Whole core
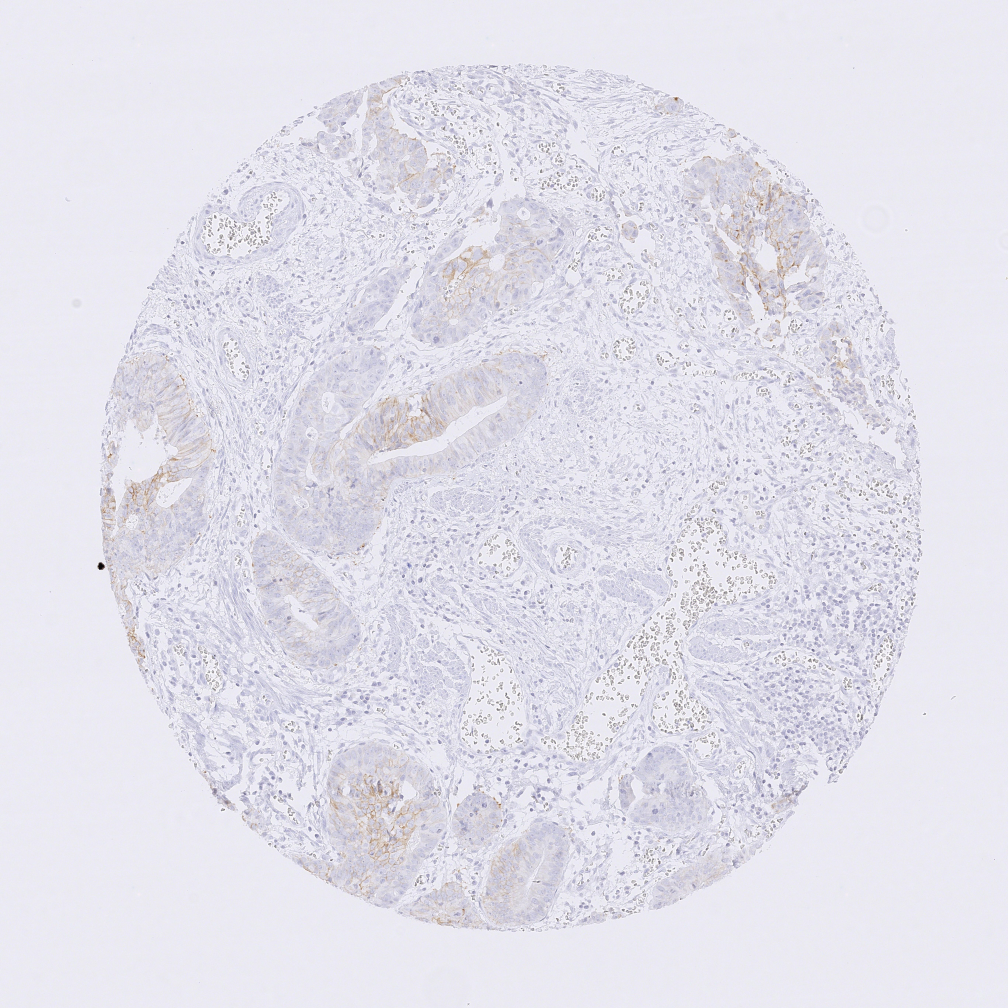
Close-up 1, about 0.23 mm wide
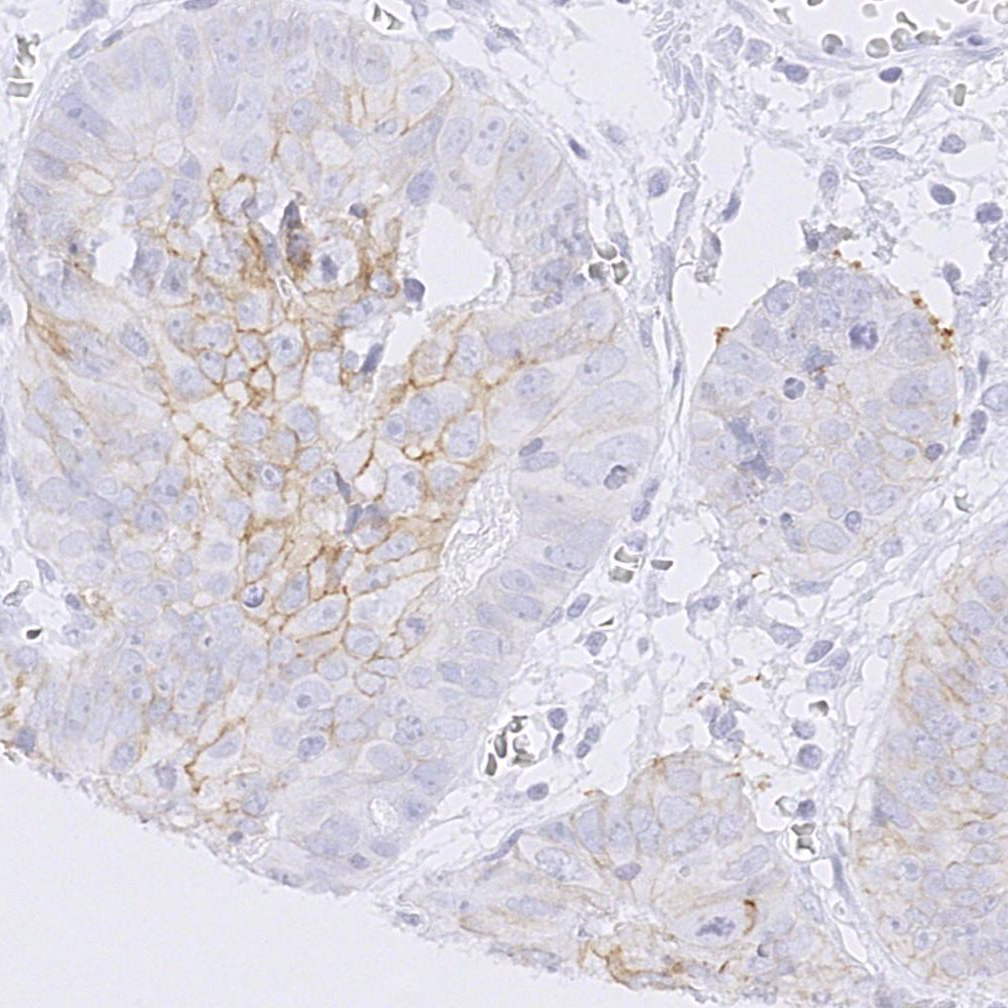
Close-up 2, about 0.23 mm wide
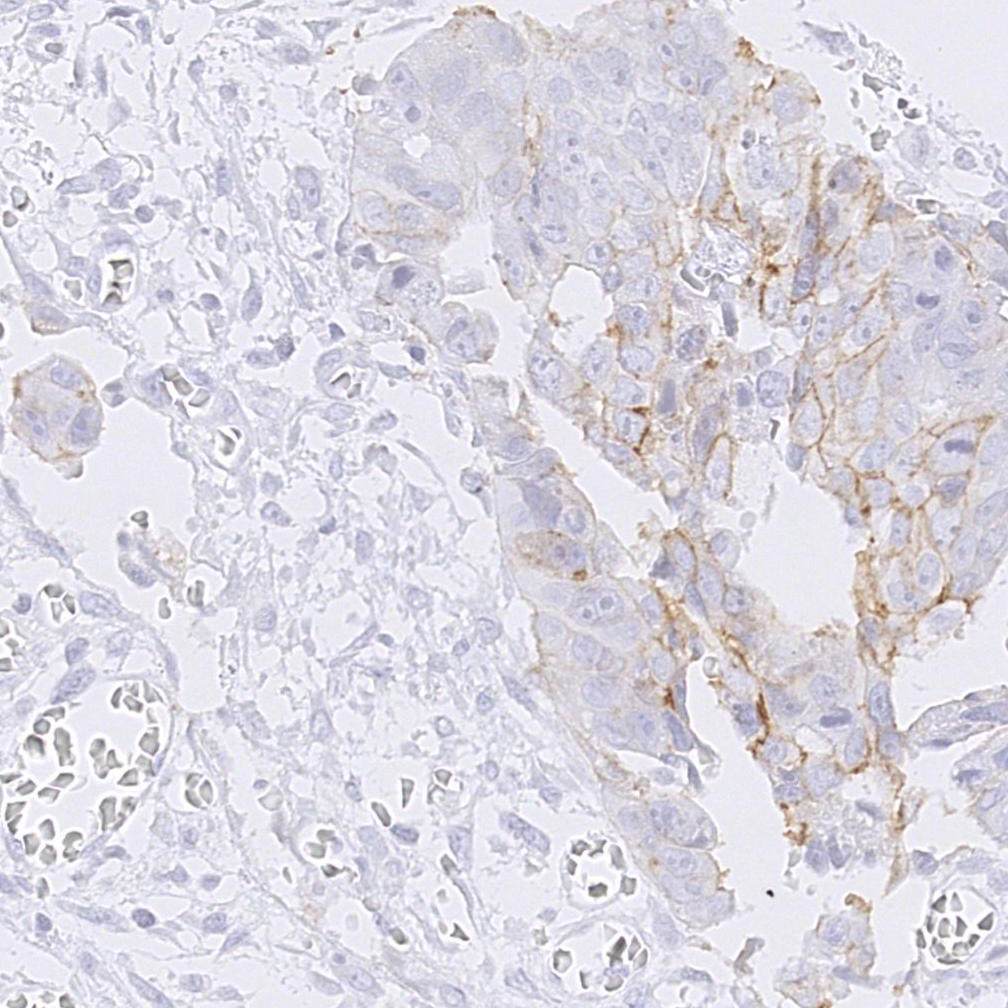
Tissue core of gastroesophageal adenocarcinoma, HER2 immunostain.
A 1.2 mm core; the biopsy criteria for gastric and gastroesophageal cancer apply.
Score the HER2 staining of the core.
Equivocal for HER2 by immunohistochemistry (score 2+).
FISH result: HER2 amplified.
The final HER2 status is positive.